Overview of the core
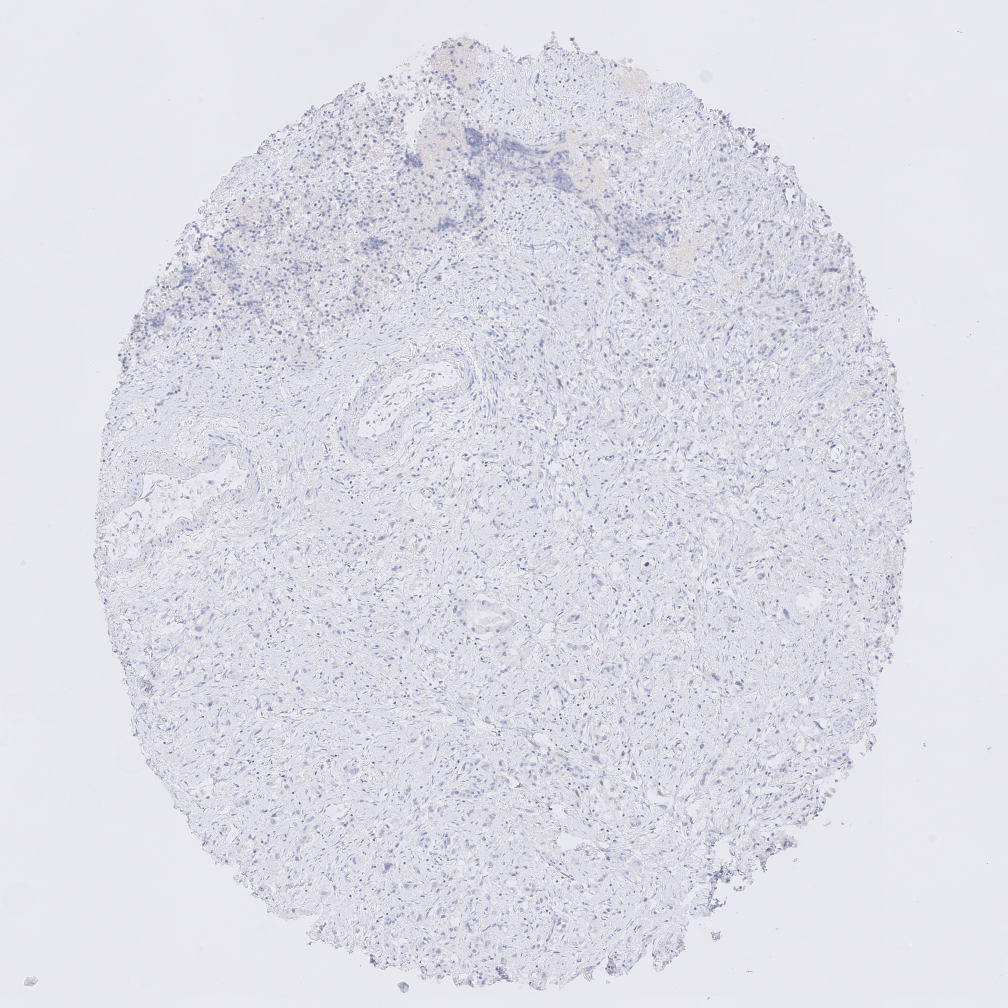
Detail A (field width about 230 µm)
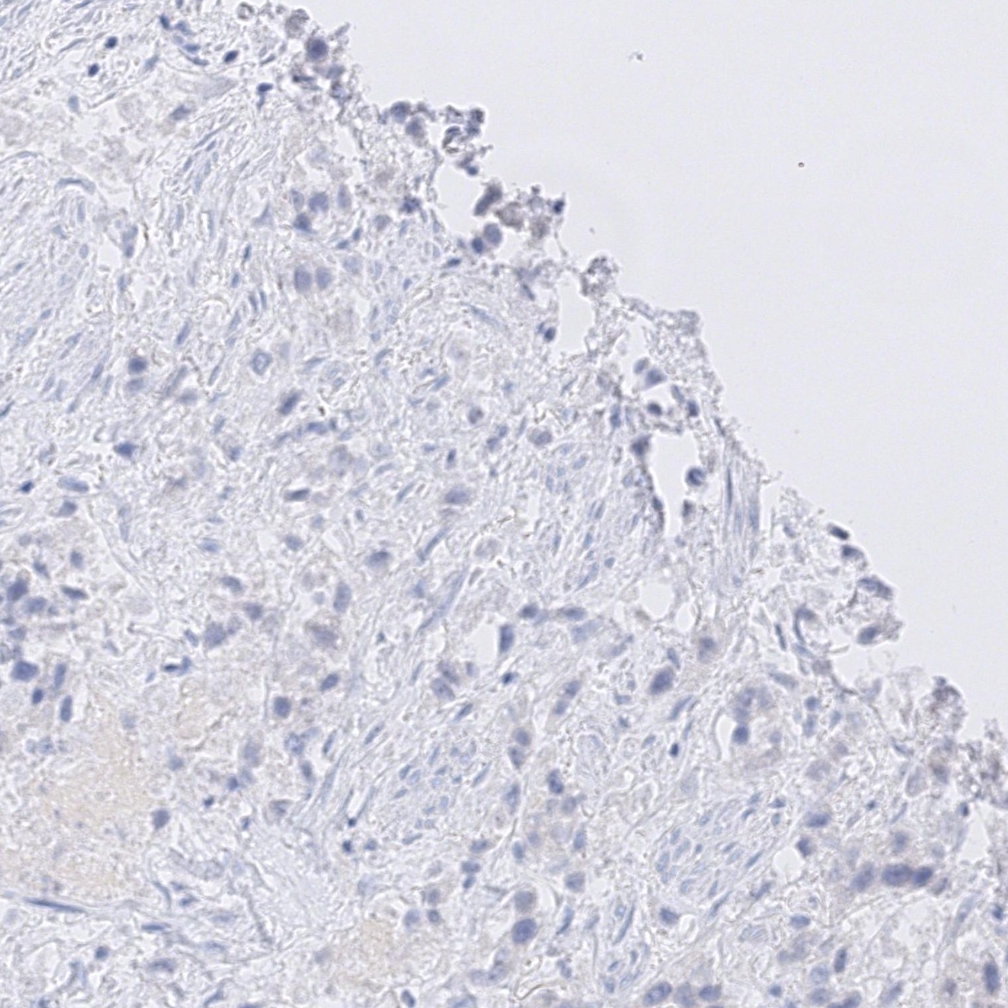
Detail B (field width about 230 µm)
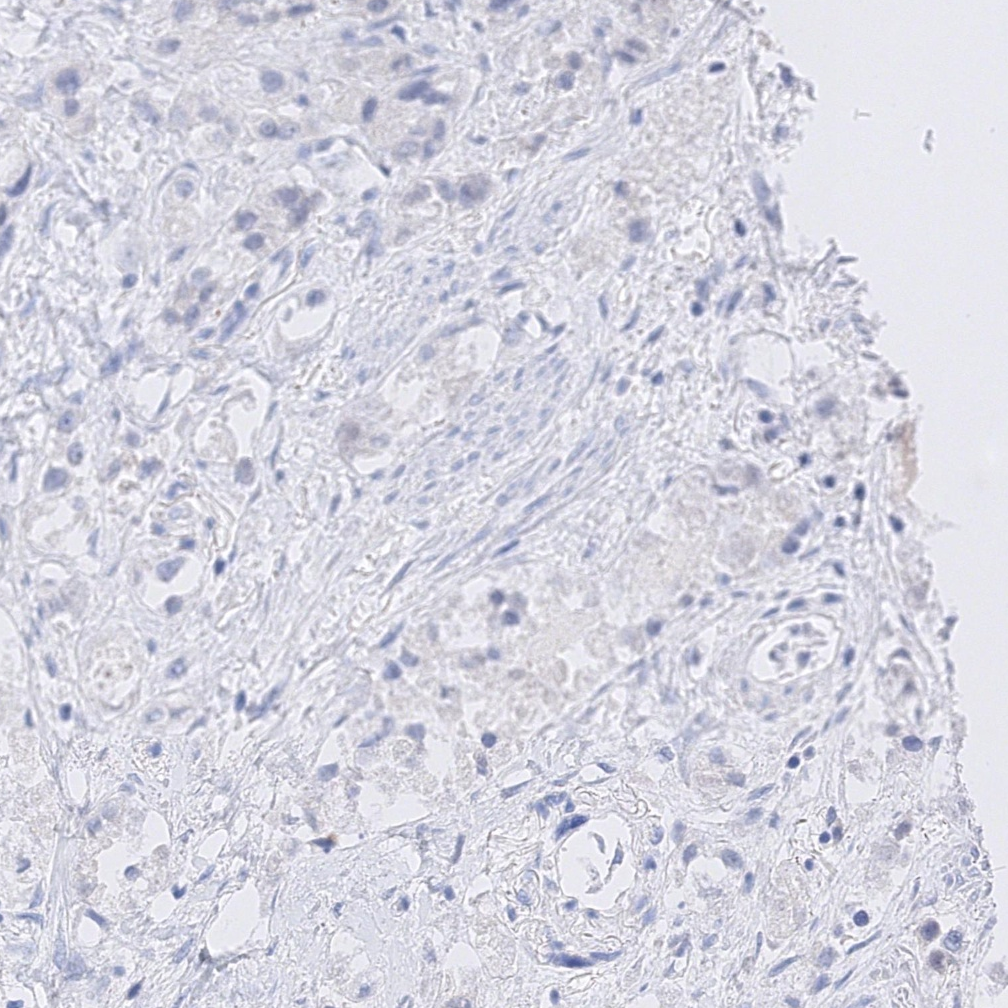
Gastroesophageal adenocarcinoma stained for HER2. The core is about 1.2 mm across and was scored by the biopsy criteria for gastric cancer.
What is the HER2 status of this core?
HER2 status: negative.